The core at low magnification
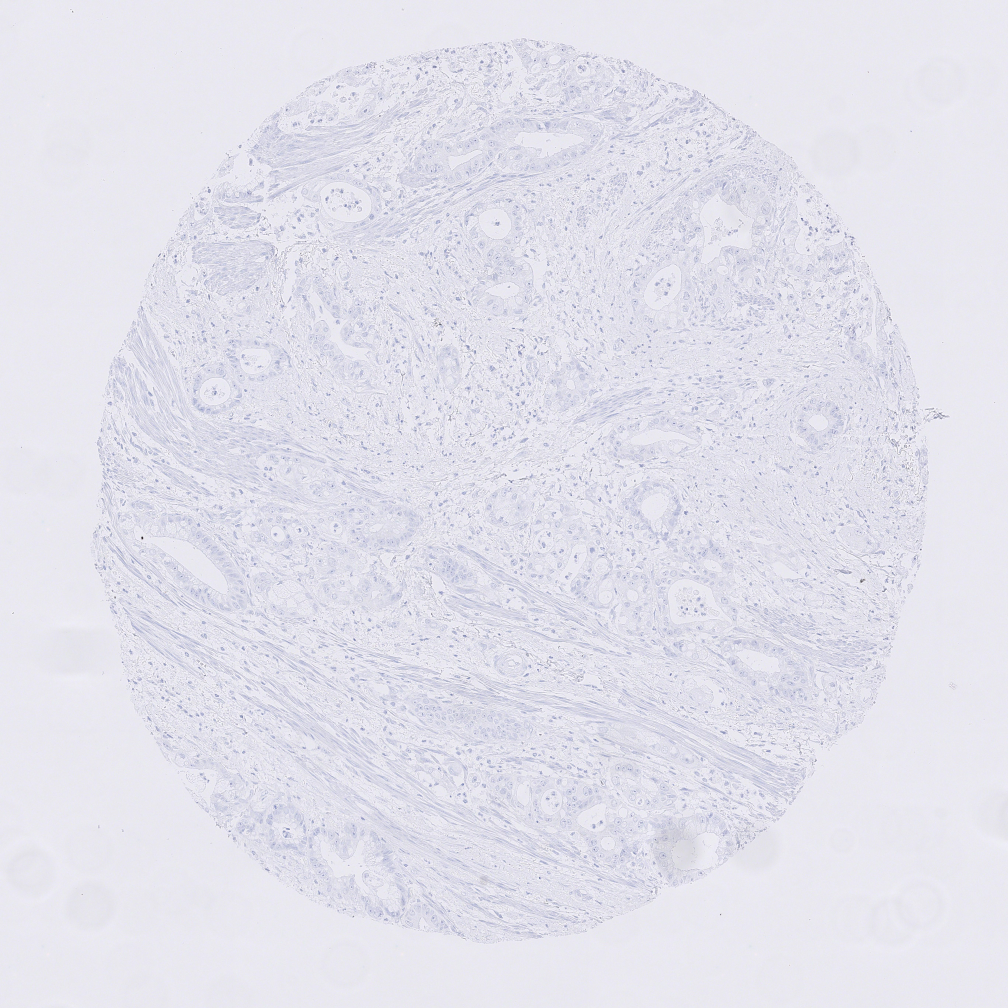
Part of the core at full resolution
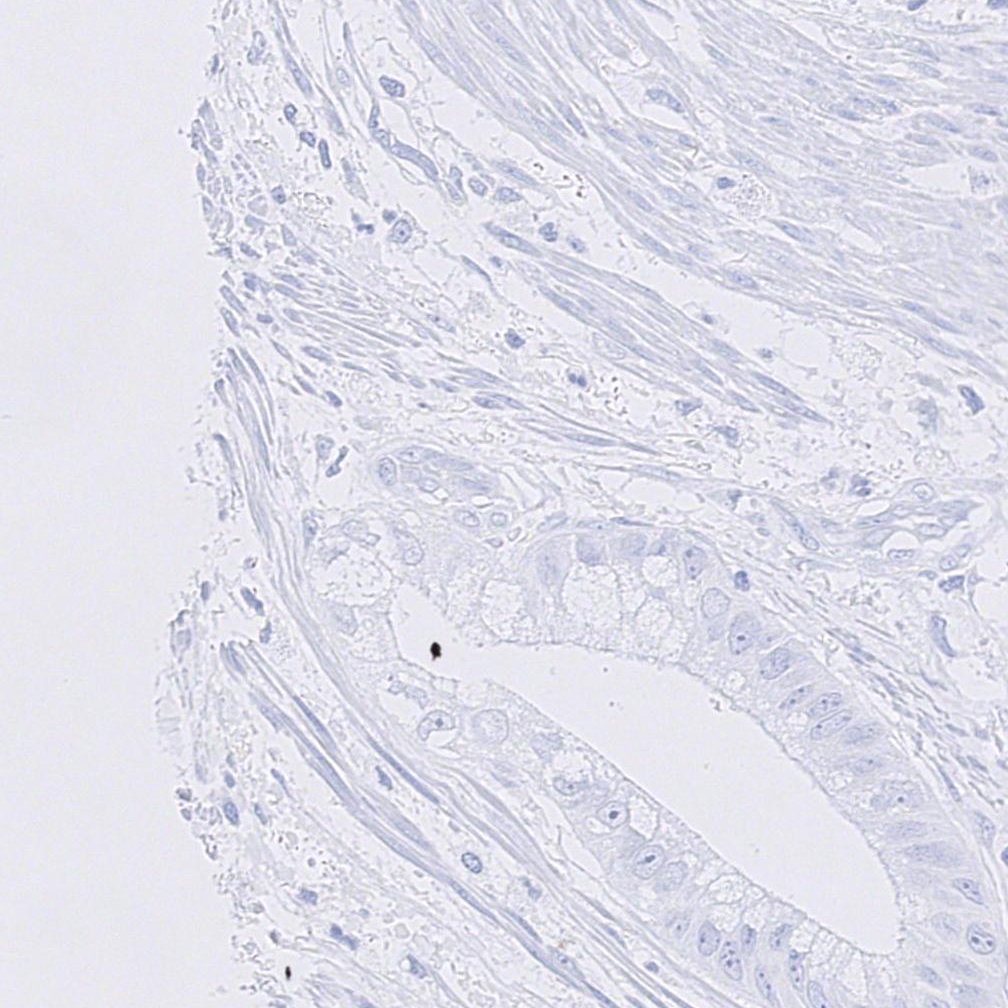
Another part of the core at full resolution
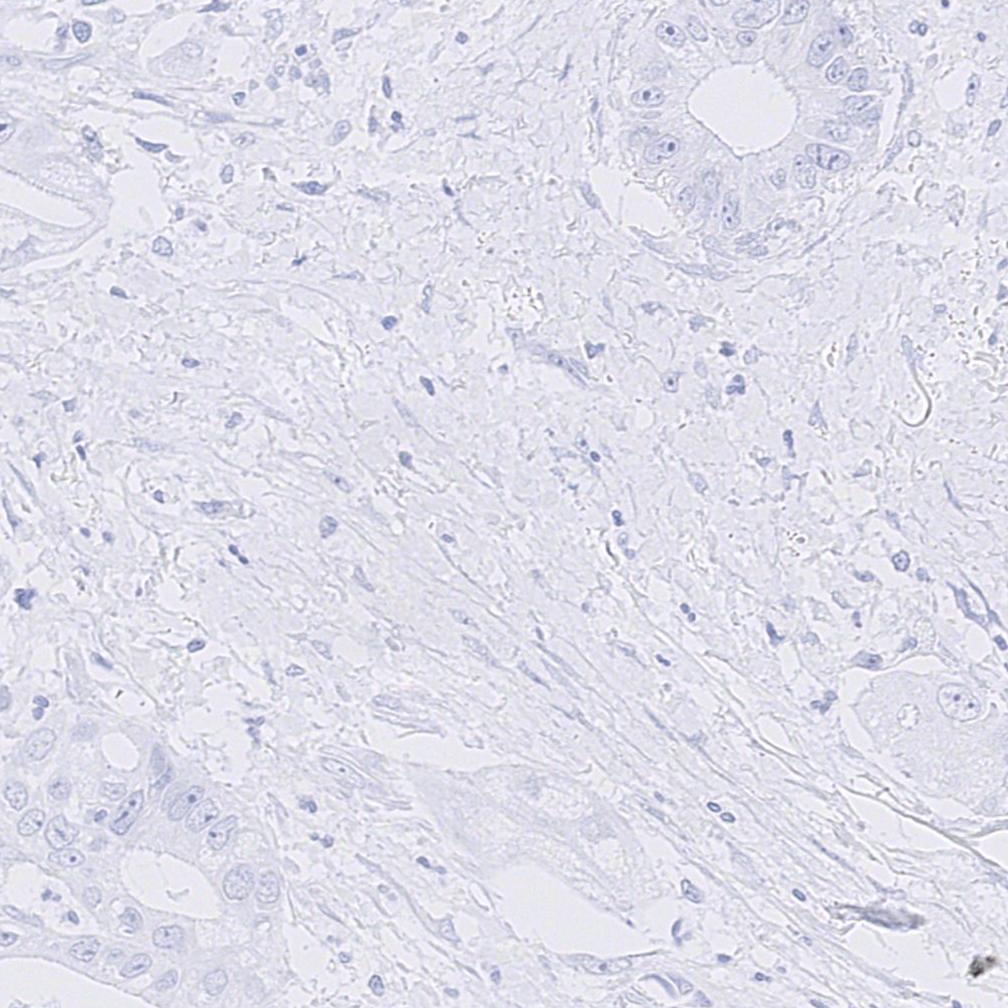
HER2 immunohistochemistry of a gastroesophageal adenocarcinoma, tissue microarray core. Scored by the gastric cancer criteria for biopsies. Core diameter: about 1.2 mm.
HER2 score: 0
Interpretation: negative